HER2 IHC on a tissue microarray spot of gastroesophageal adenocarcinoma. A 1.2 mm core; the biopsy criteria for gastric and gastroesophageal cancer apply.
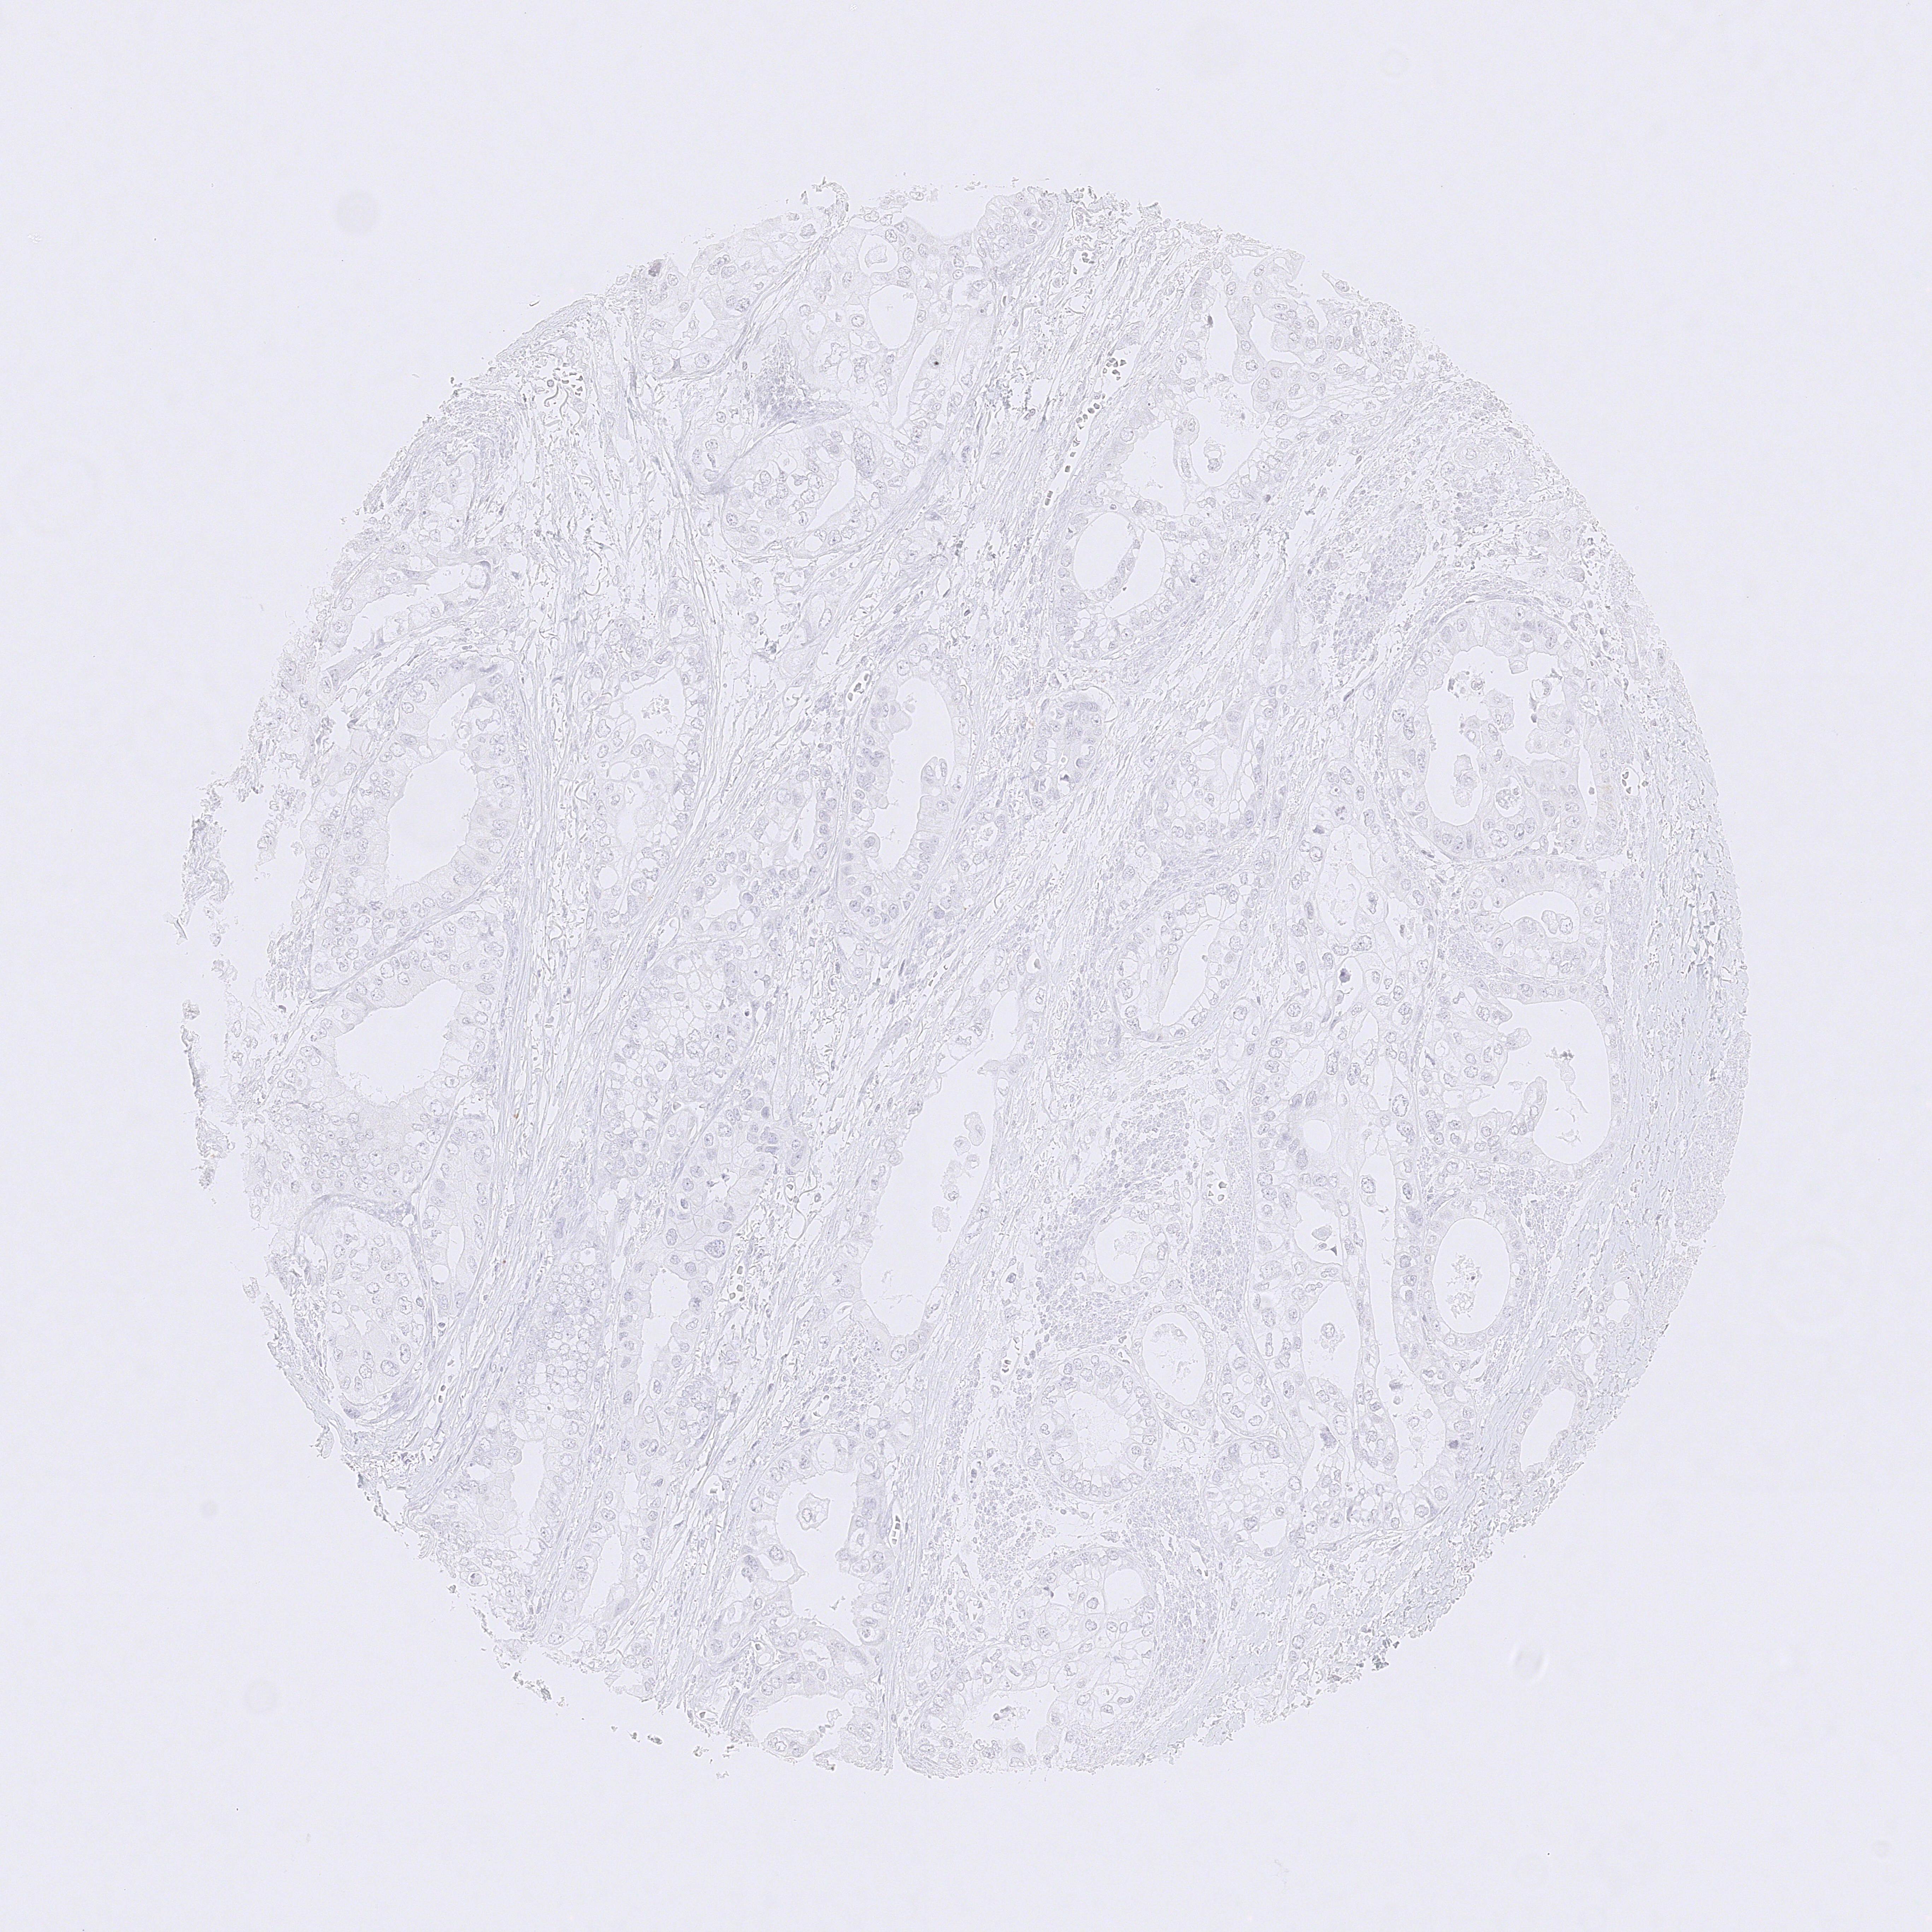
HER2 score: 0
Interpretation: negative